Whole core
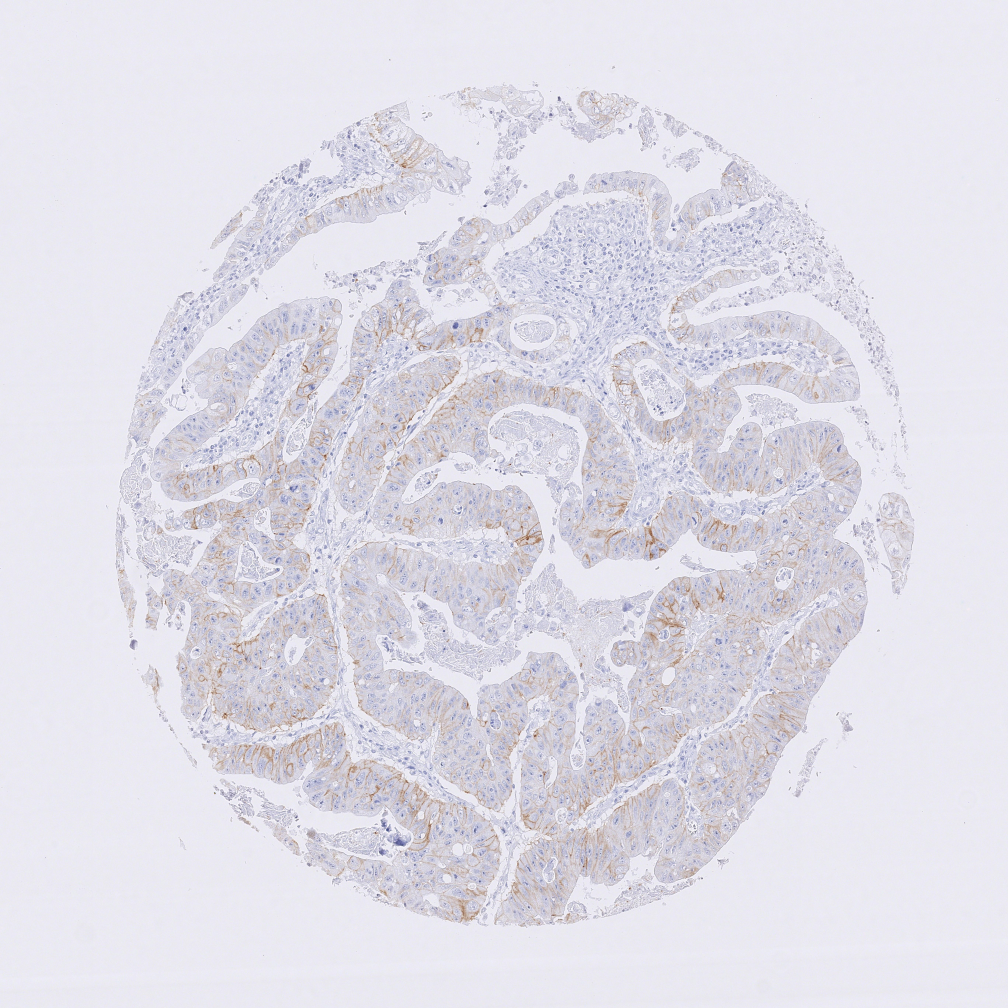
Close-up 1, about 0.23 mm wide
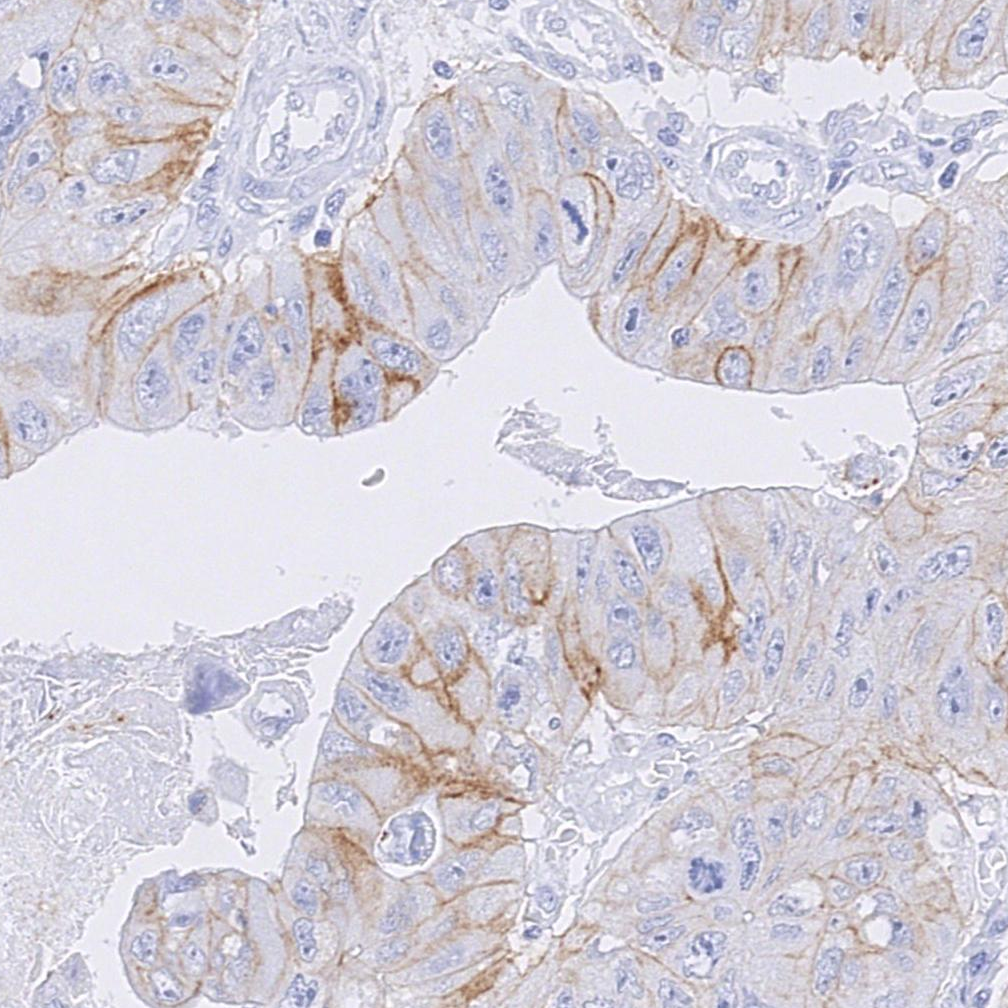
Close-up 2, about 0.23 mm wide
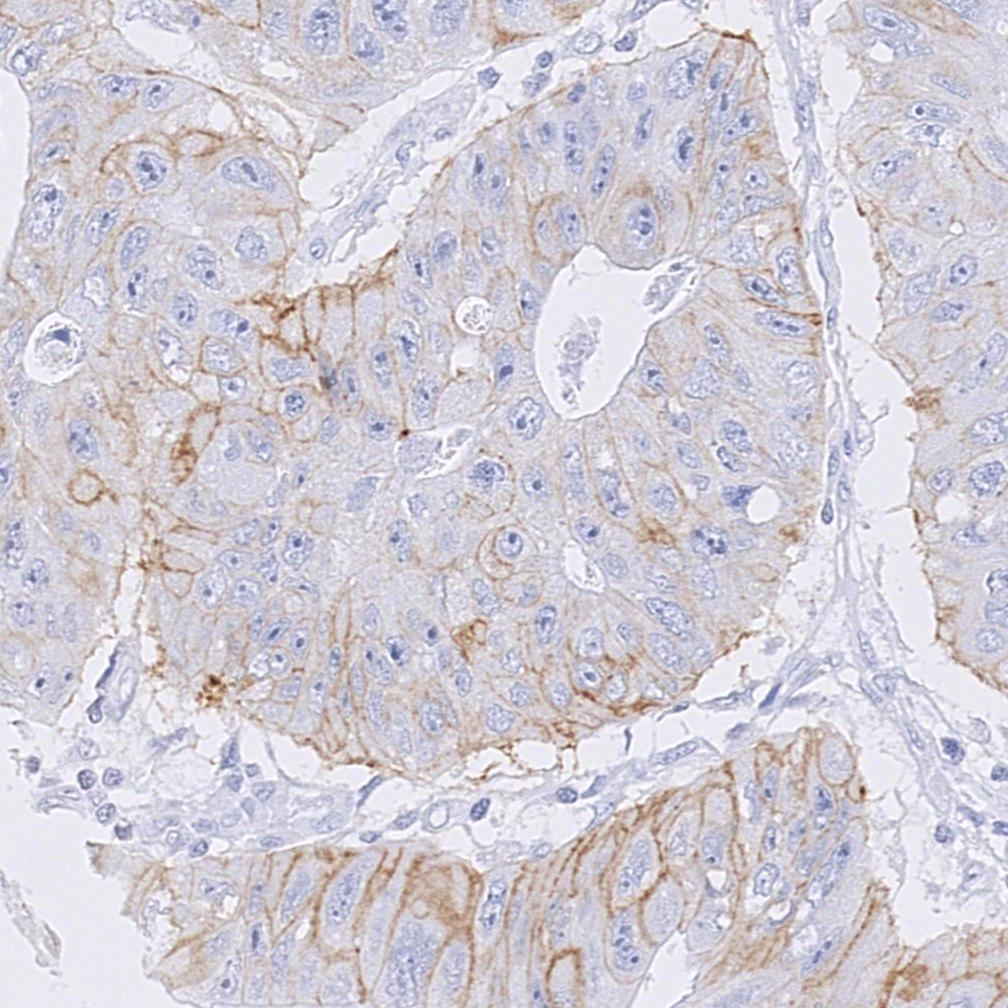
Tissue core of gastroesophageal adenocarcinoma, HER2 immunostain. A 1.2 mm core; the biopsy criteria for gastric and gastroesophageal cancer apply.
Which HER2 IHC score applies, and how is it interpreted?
HER2 score: 2+, equivocal. This score means weak to moderate complete, basolateral or lateral membrane staining in a group of at least 5 tumor cells.
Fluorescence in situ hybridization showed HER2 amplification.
The final HER2 status is positive.